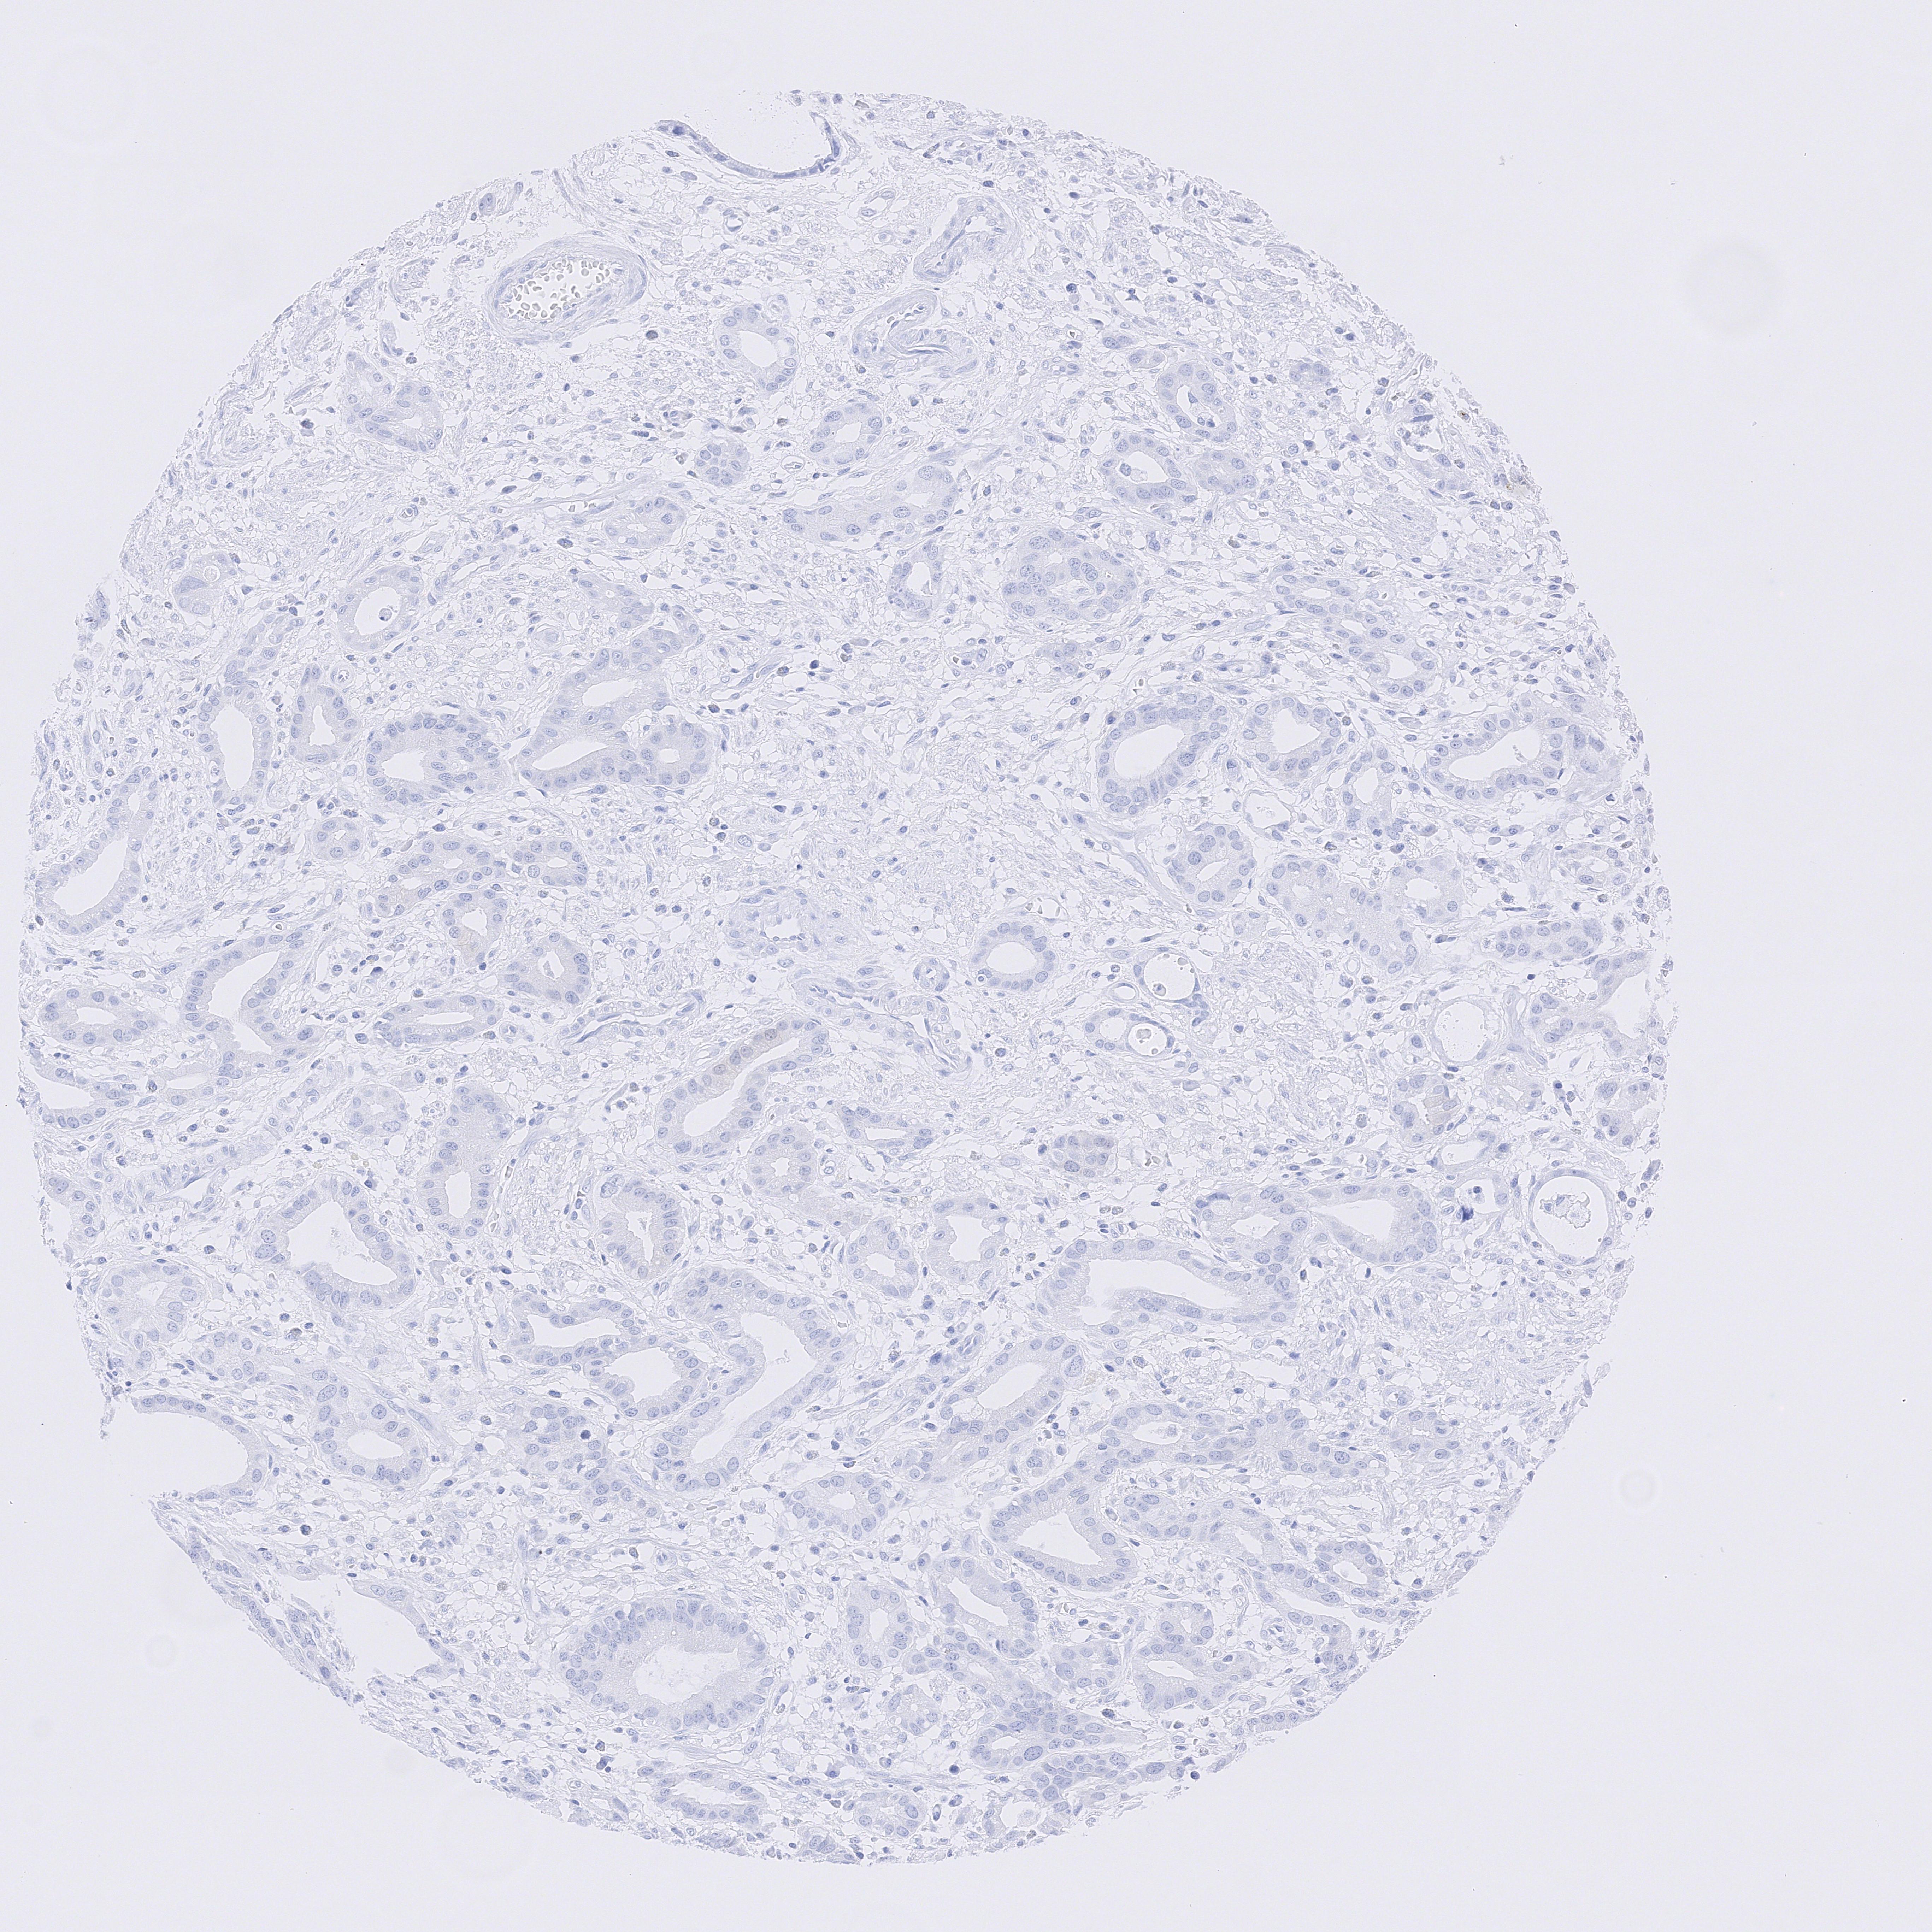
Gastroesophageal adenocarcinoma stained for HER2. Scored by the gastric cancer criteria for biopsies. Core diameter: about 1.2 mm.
HER2 score: 0
Interpretation: negative